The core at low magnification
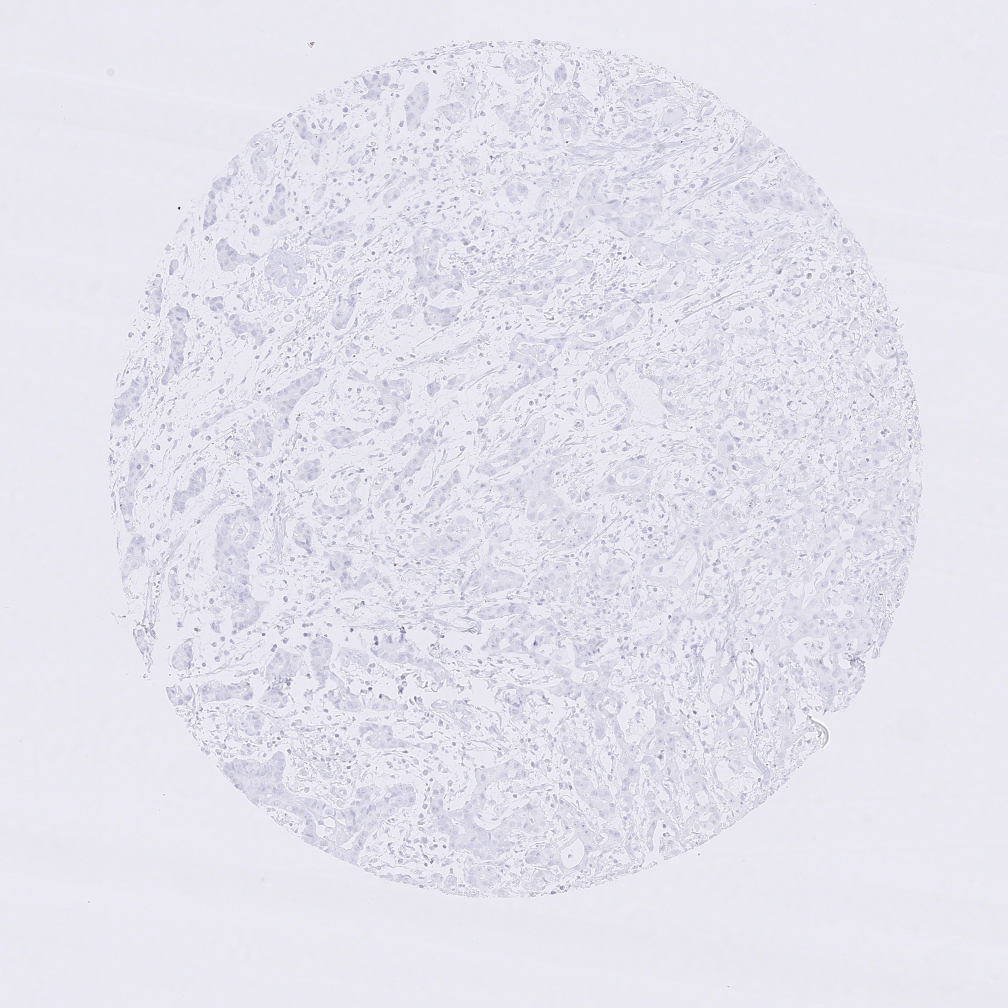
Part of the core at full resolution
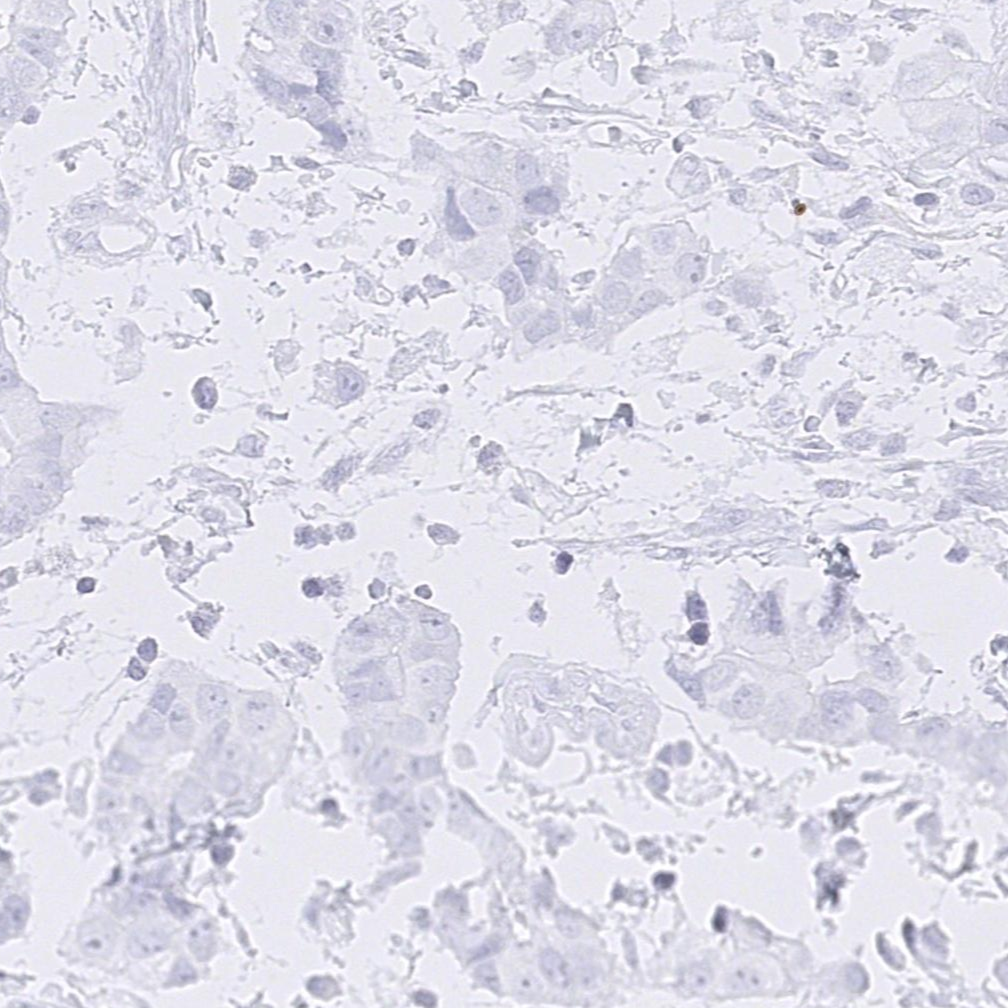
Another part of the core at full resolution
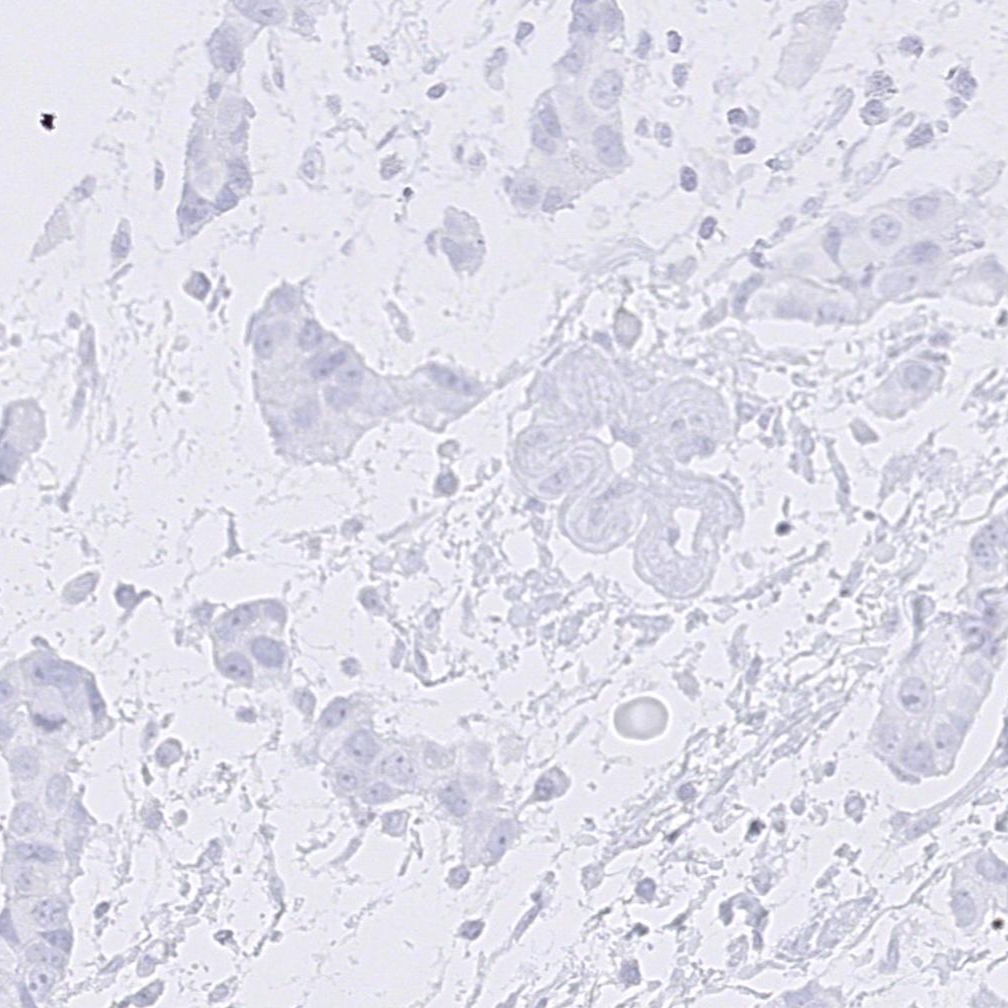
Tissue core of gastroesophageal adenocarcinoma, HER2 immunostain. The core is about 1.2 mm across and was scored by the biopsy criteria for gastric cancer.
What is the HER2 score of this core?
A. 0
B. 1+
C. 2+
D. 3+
A. 0